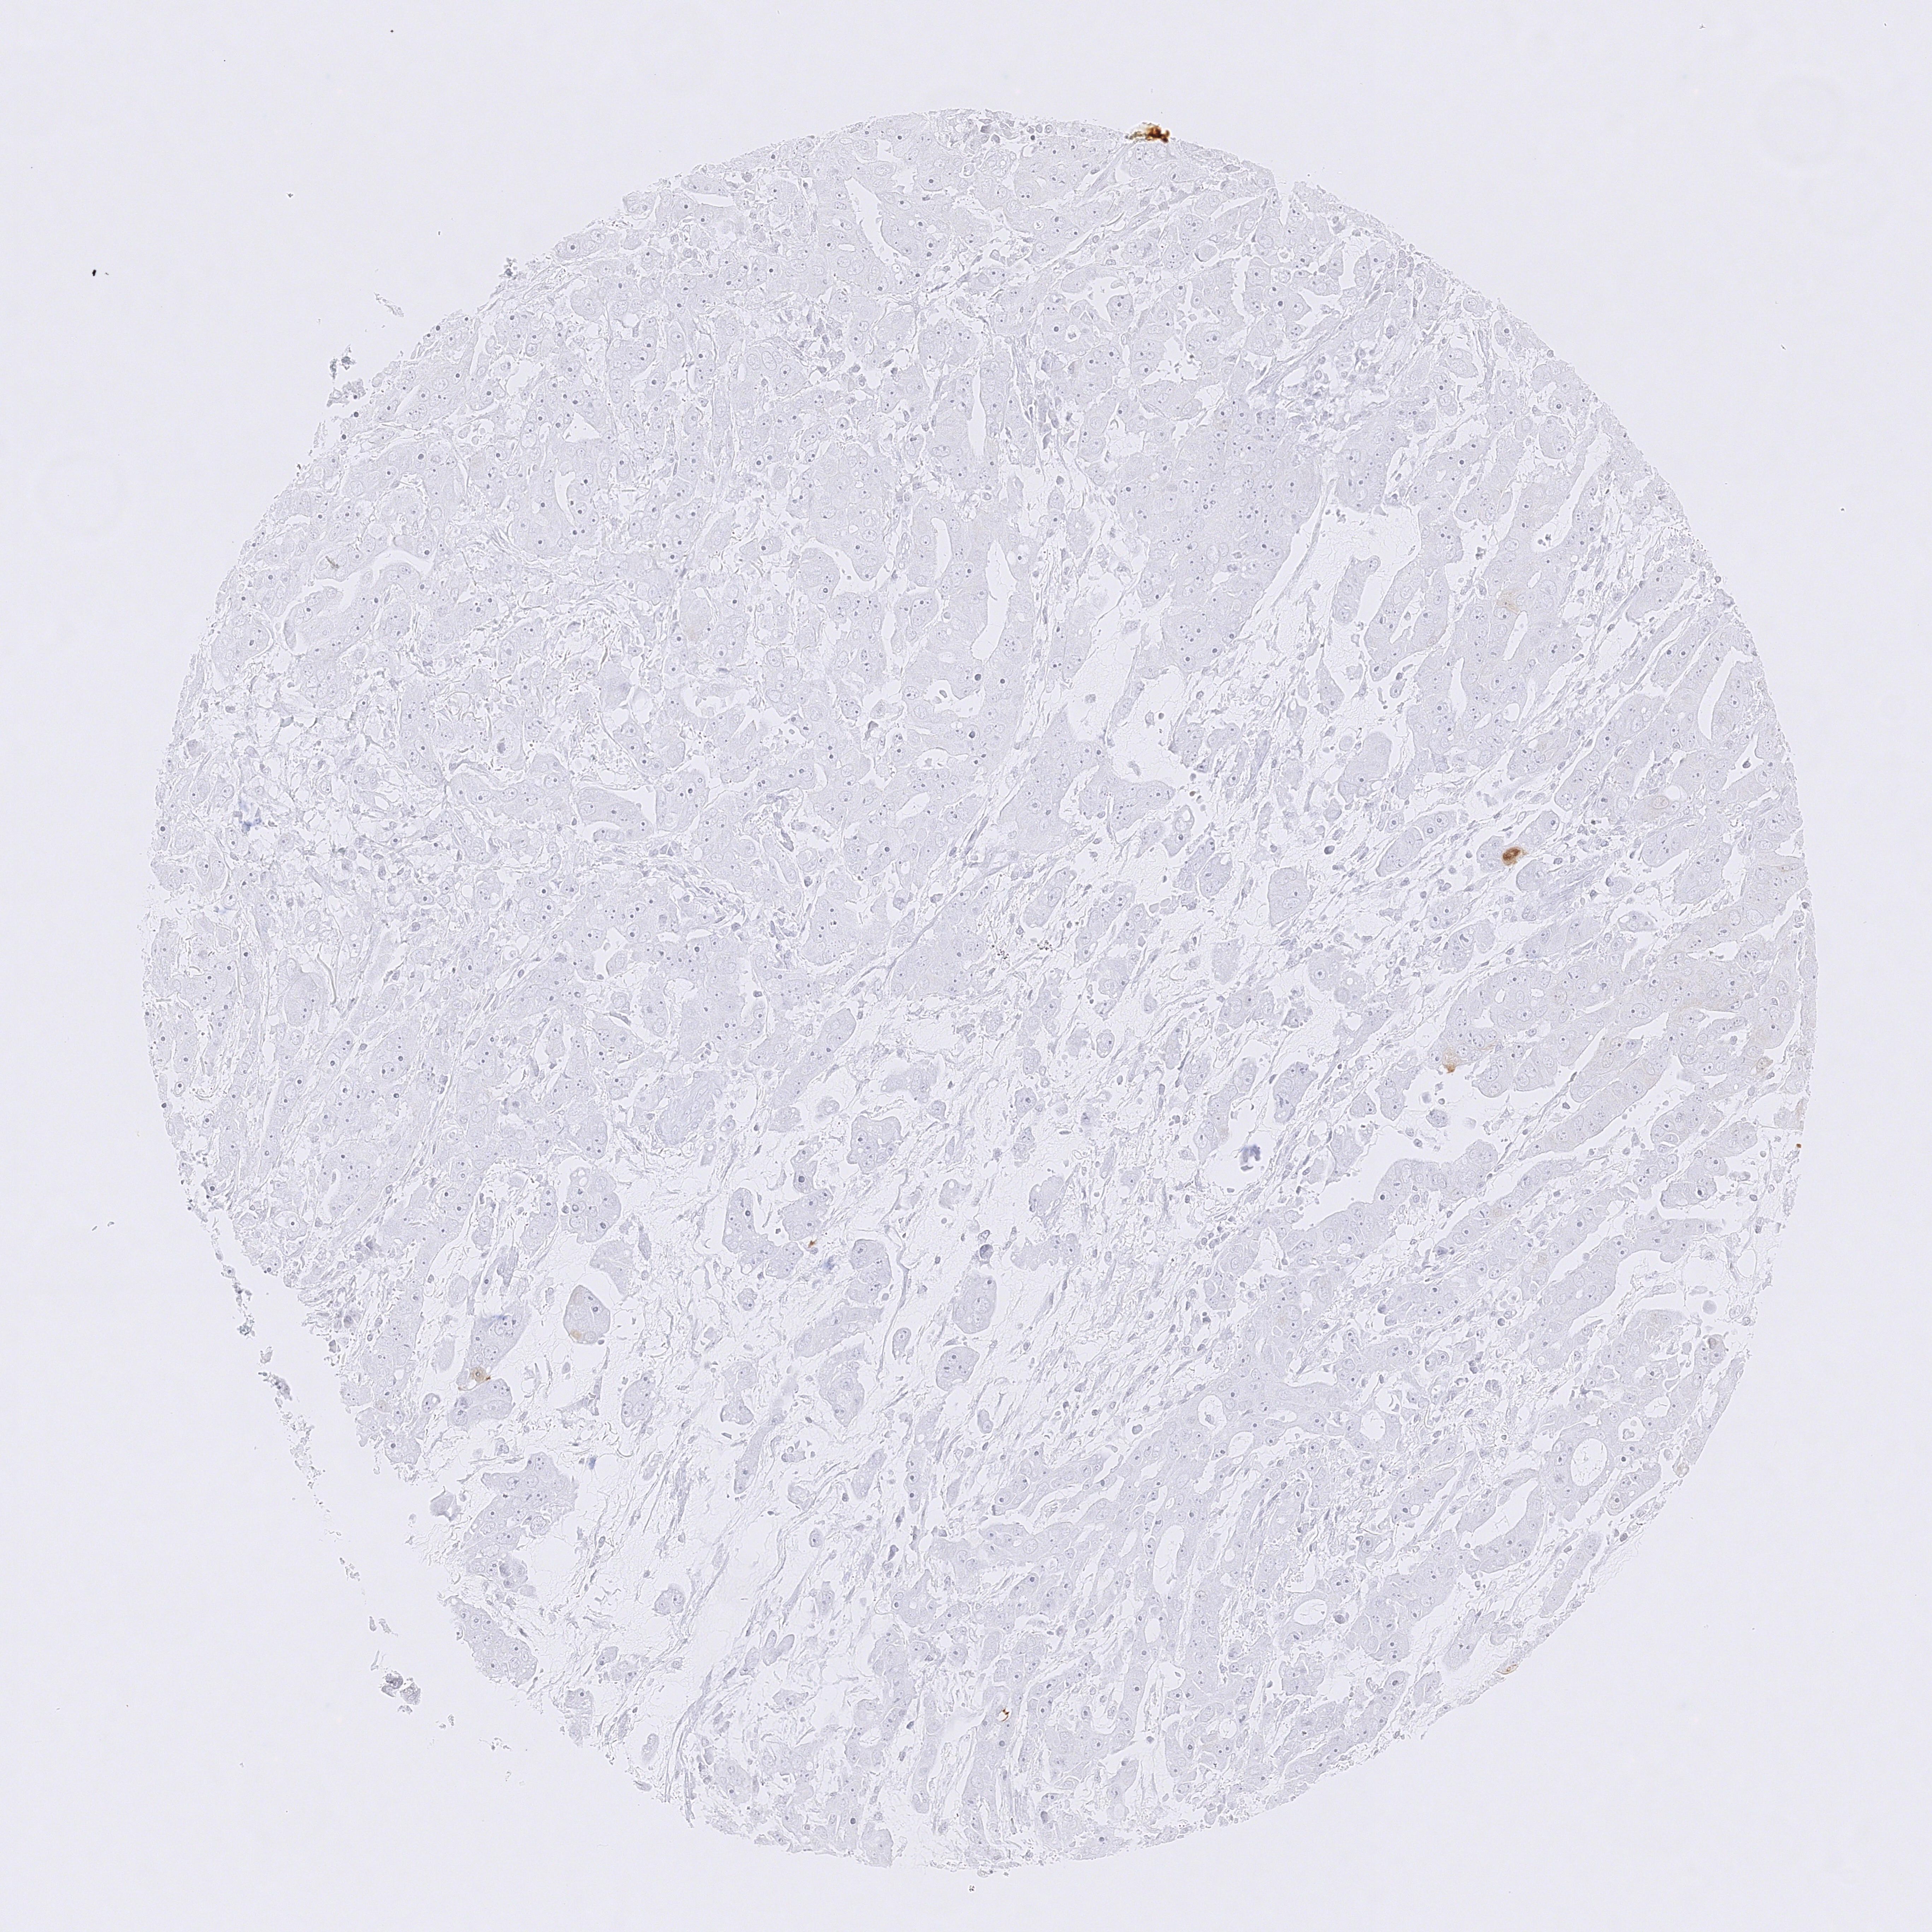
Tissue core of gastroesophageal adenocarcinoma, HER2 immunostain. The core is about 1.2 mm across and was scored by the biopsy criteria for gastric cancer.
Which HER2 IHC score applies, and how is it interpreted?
HER2 score 0, defined as no group of 5 or more tumor cells with membrane staining. The result is negative.